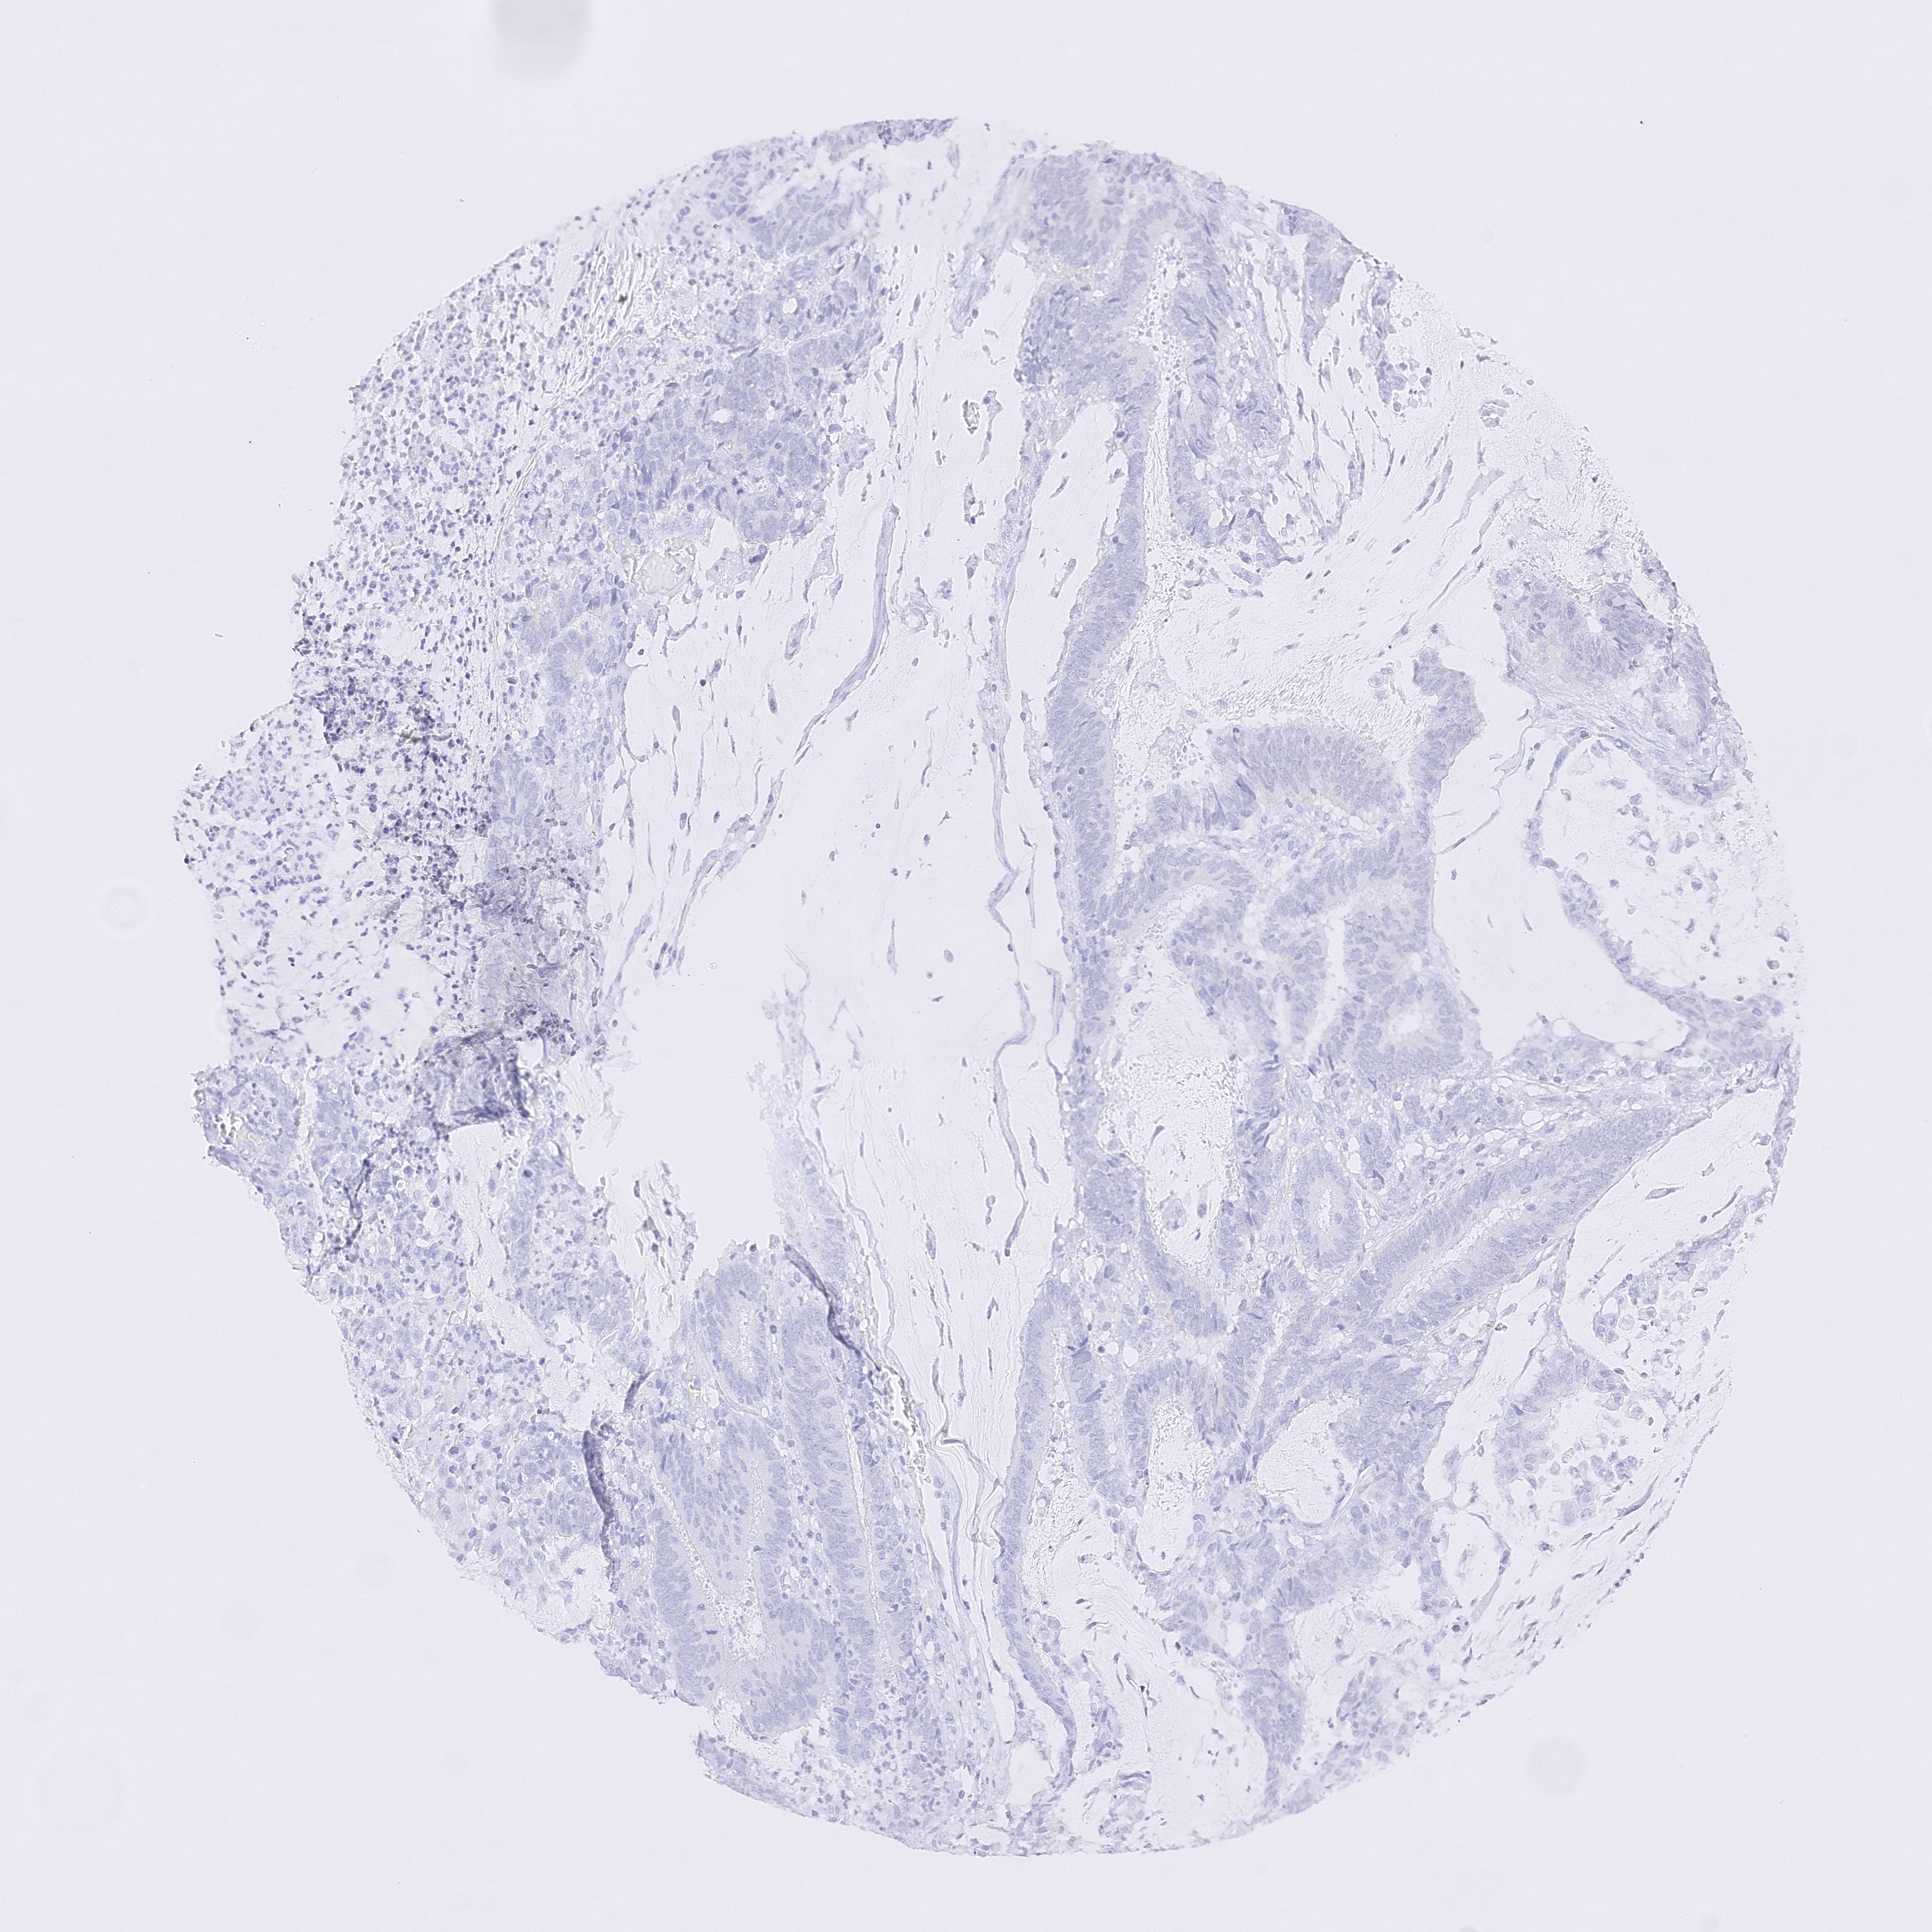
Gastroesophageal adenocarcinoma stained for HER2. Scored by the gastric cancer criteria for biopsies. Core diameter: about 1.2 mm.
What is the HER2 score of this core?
Score 0, which is negative.